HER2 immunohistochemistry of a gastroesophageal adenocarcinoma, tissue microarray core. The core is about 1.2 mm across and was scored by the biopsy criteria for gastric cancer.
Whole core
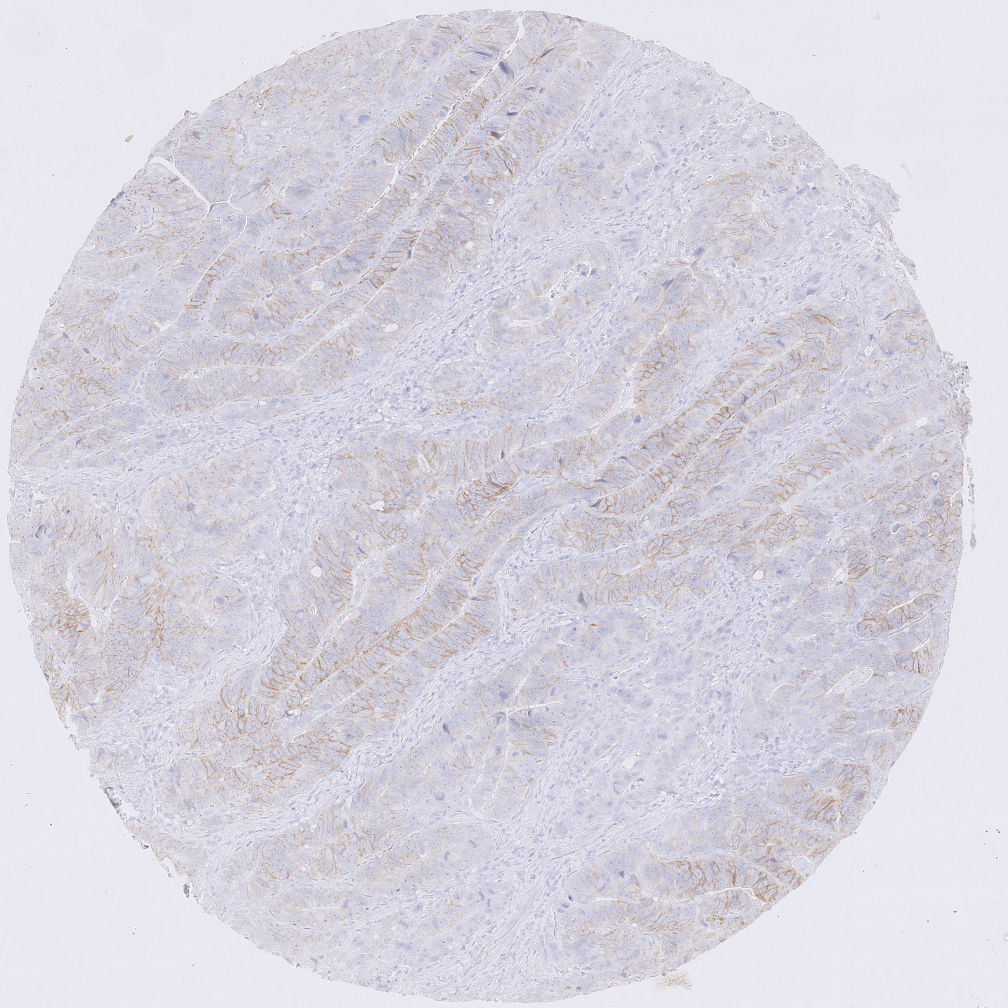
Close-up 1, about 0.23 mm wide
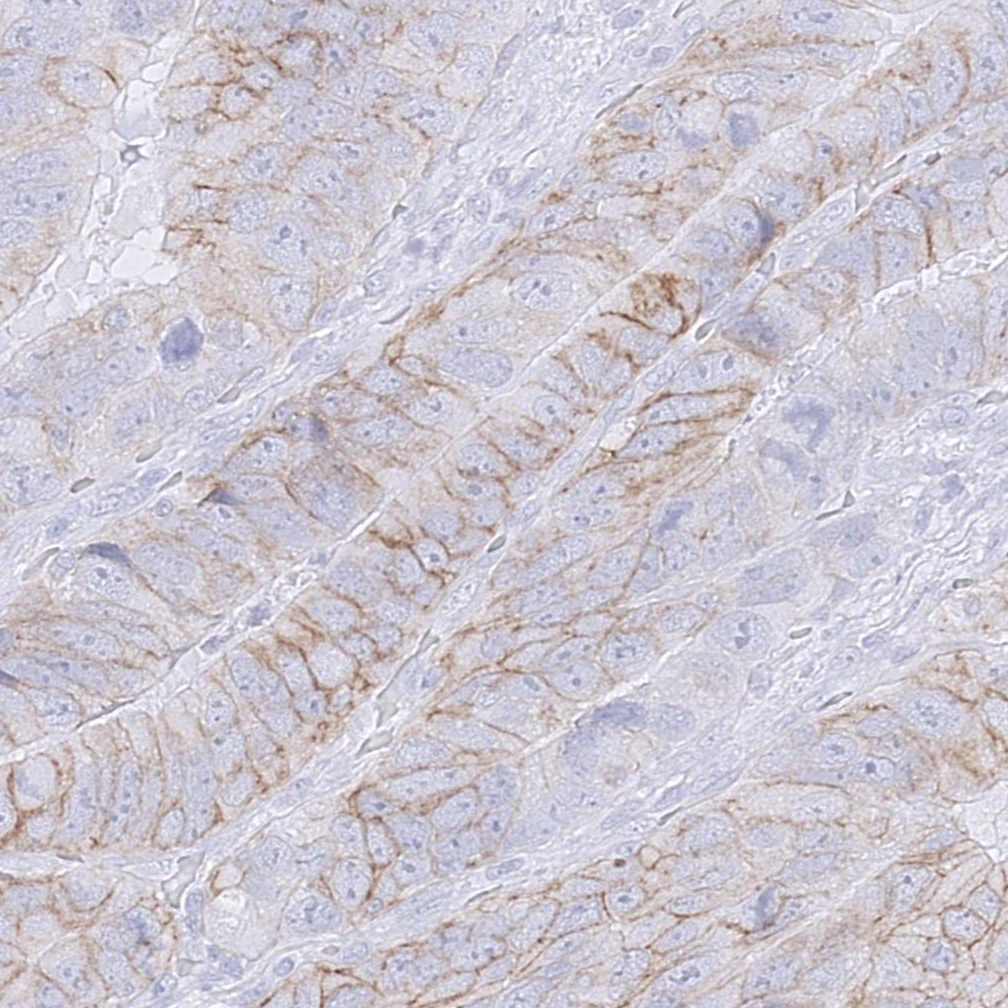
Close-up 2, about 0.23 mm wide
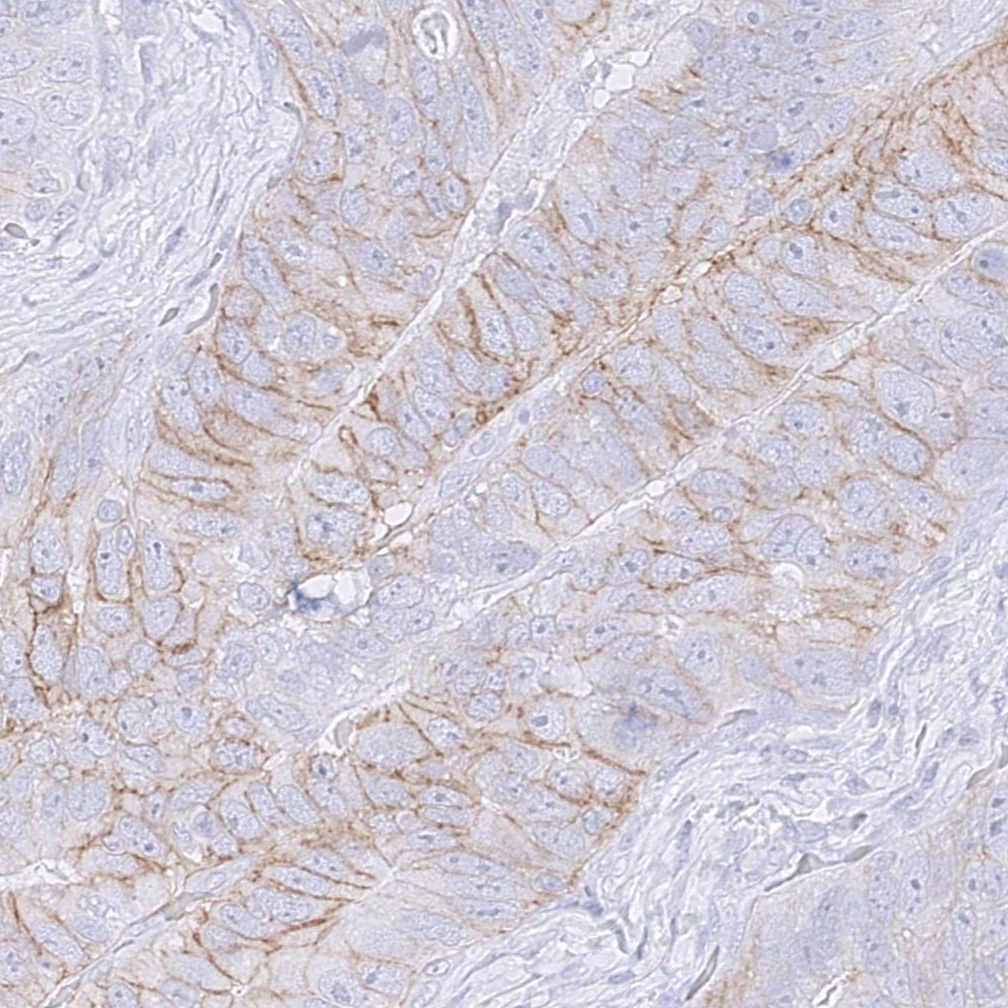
HER2 score: 2+ (equivocal).
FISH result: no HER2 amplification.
IHC 2+ with this result gives a final HER2 status of negative.